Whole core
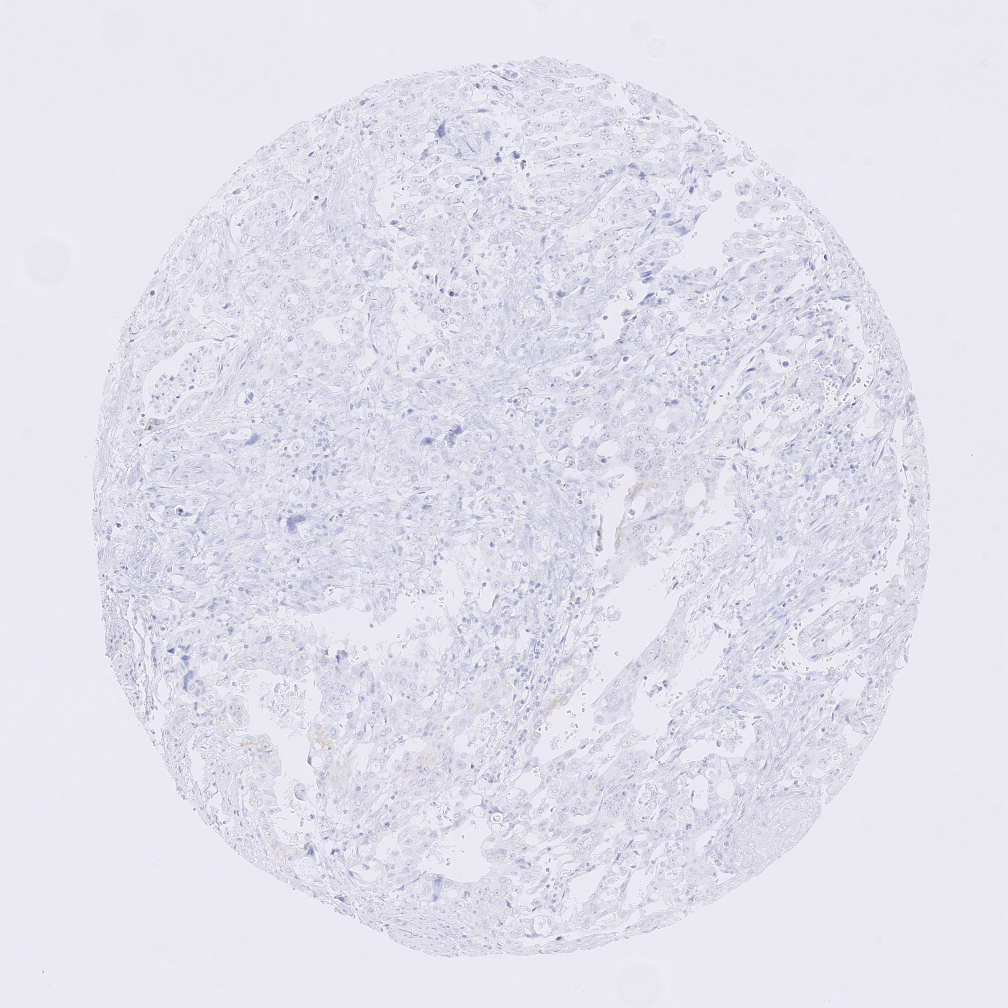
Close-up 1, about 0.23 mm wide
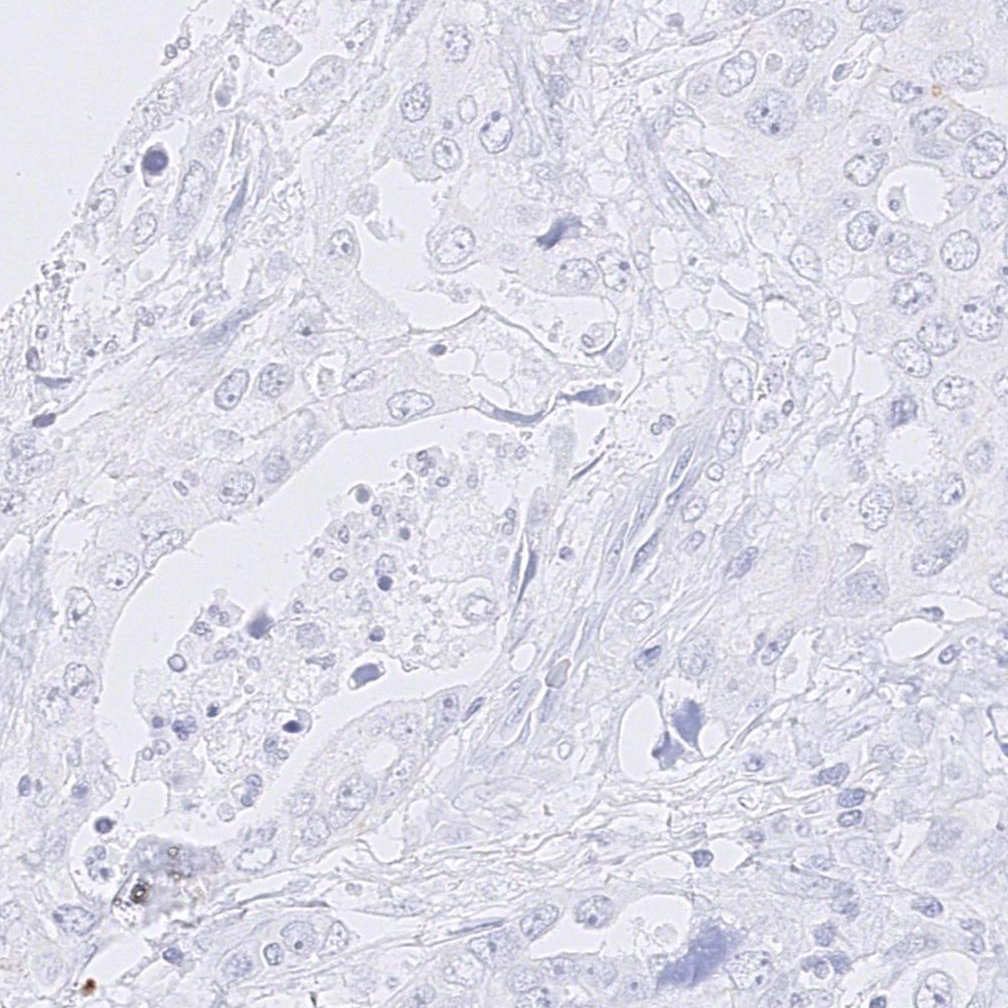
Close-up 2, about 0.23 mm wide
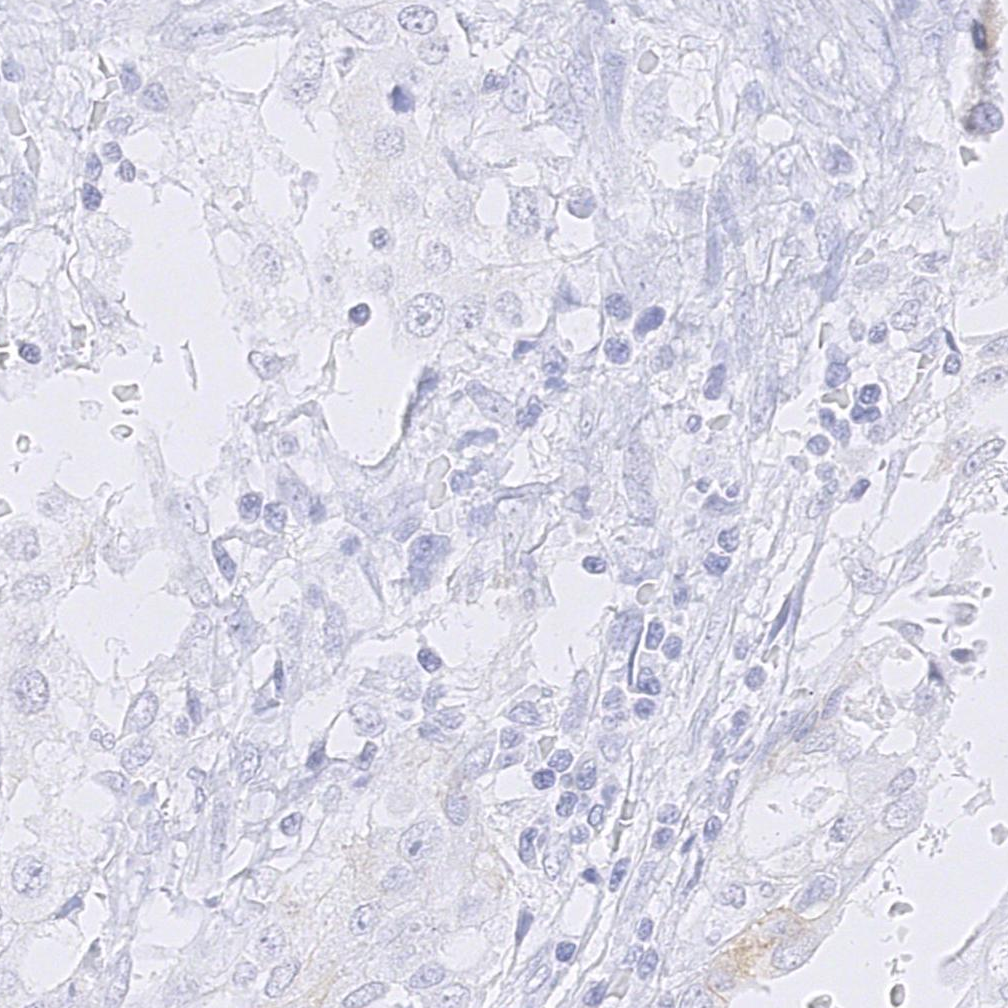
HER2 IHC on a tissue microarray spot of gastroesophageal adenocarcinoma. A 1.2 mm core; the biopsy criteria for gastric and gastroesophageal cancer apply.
HER2 IHC score: 0
Interpretation: negative